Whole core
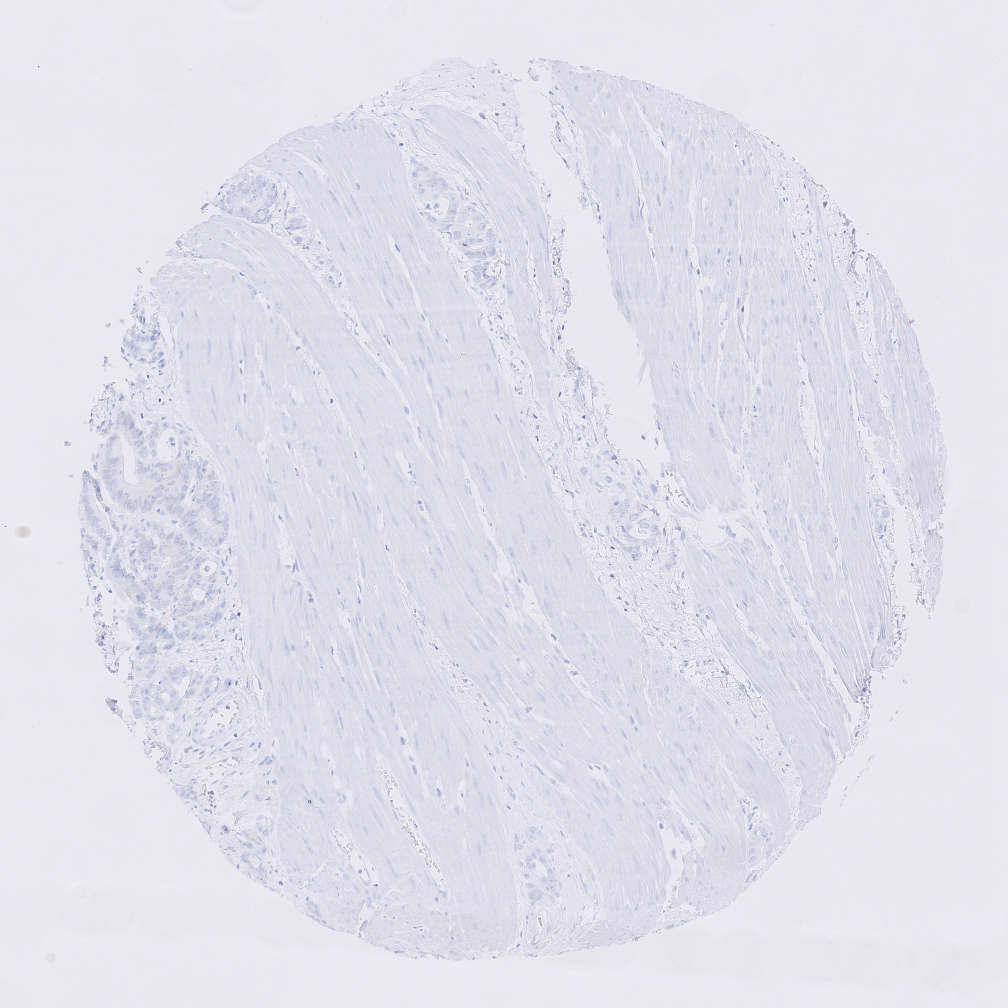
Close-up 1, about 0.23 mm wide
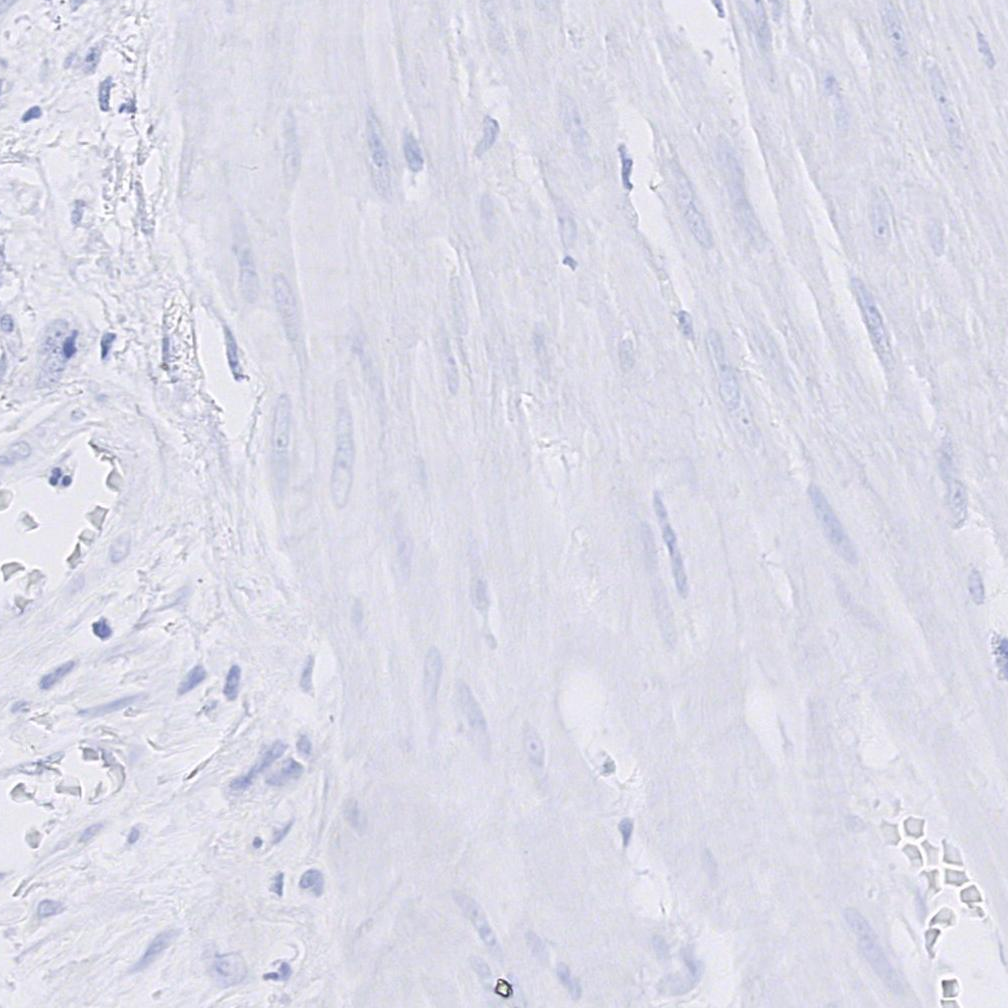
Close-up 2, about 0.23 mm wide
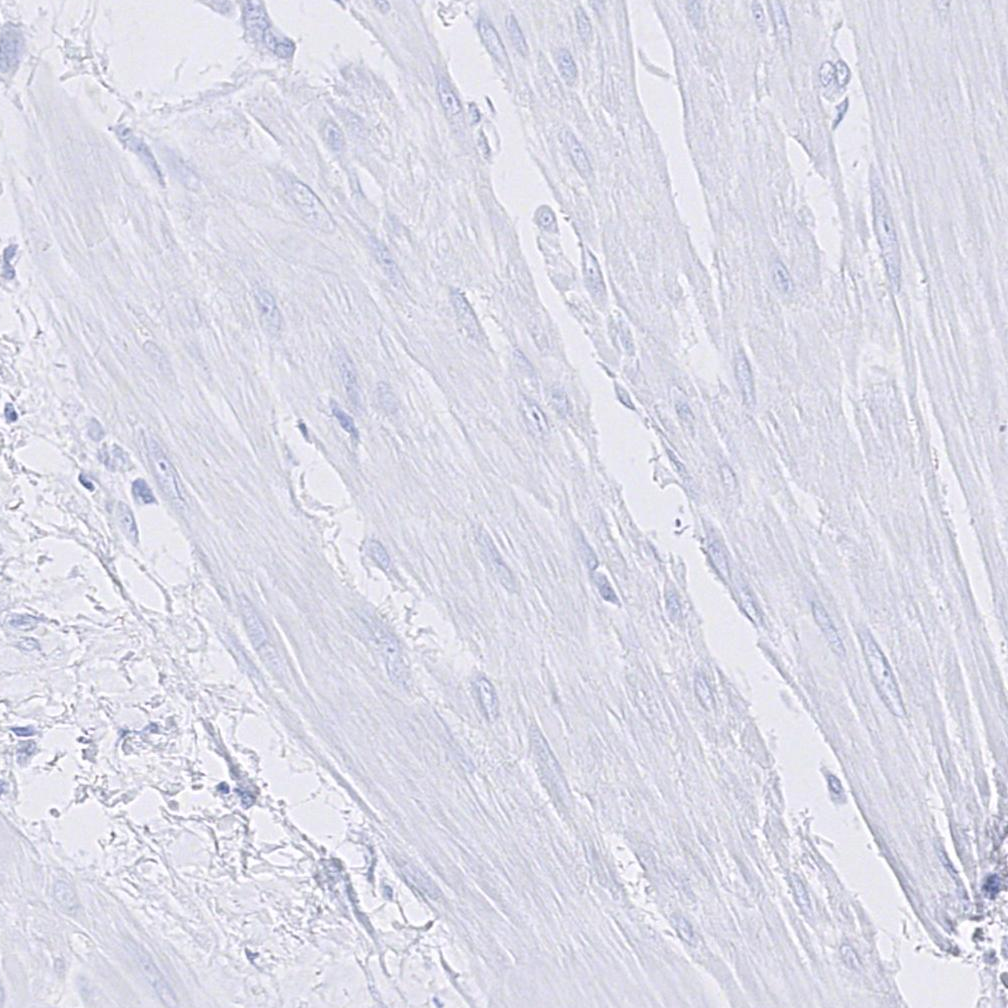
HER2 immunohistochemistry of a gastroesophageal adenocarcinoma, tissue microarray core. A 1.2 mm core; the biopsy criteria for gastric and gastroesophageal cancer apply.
HER2 IHC score: 0
Interpretation: negative